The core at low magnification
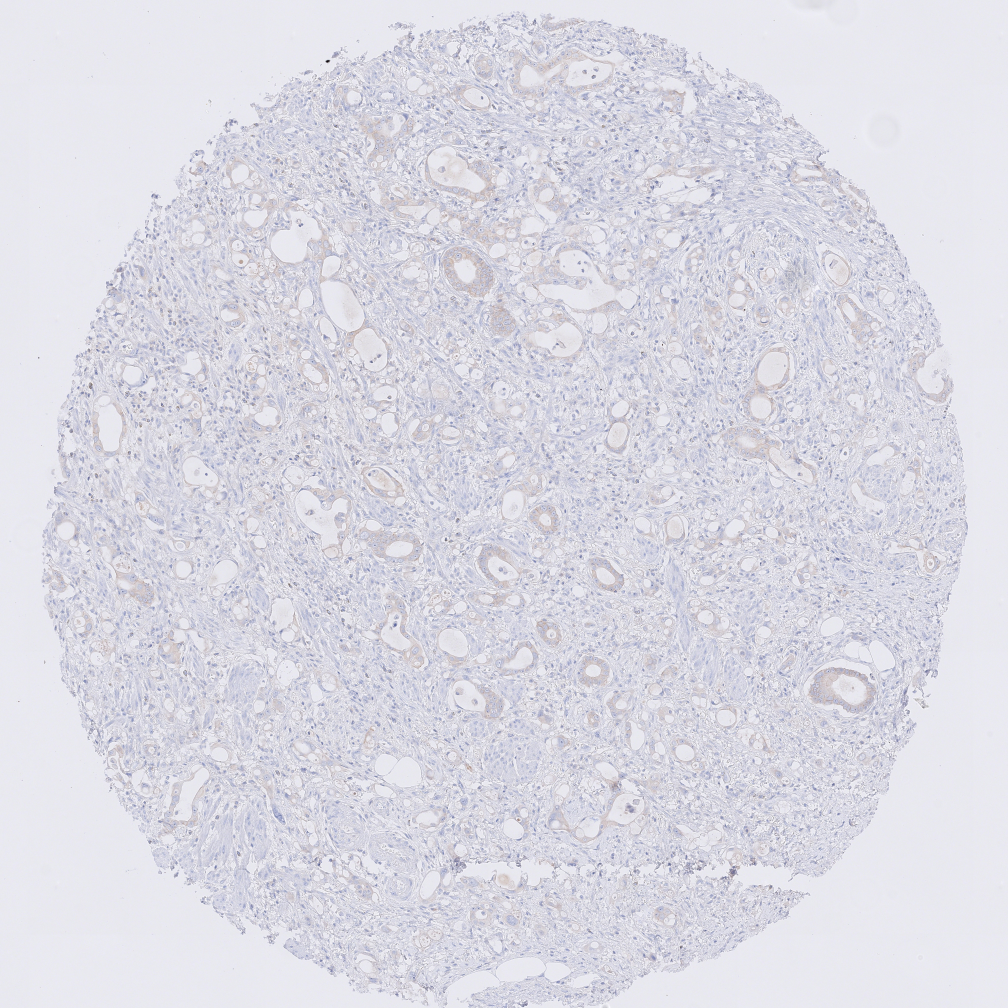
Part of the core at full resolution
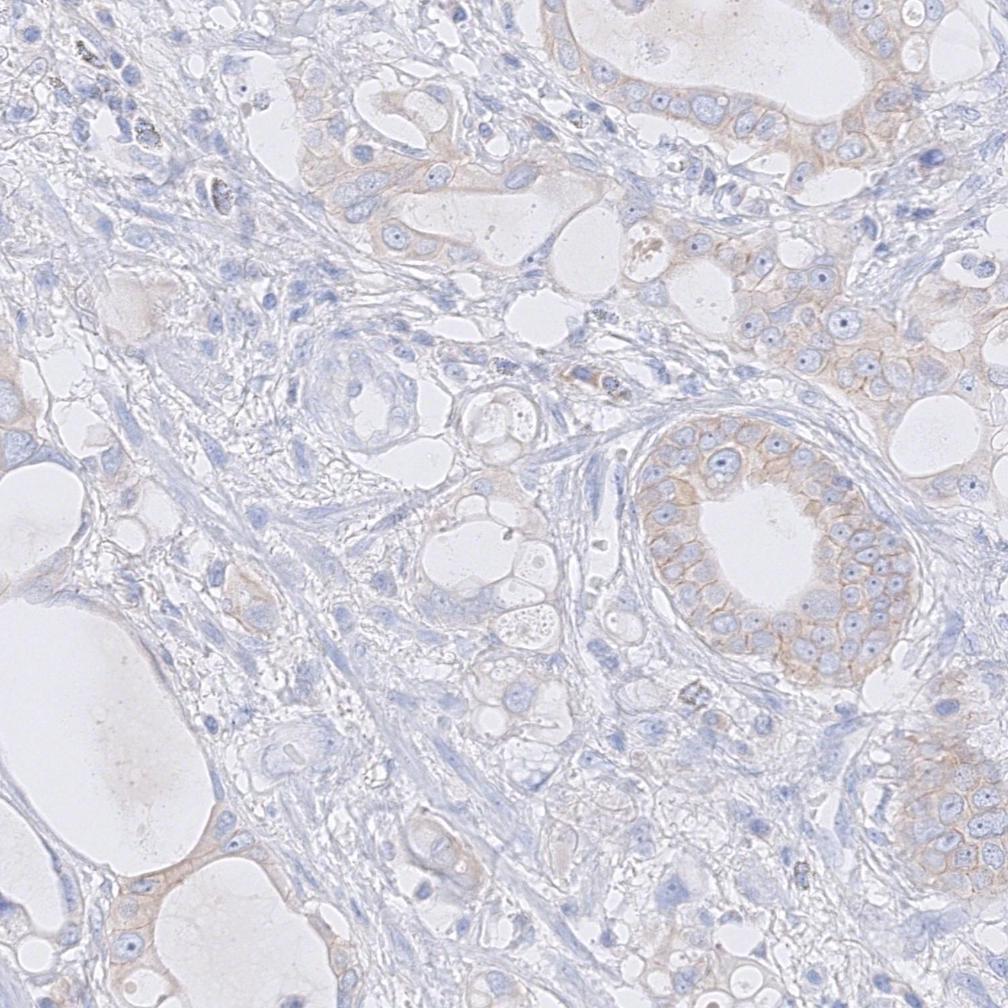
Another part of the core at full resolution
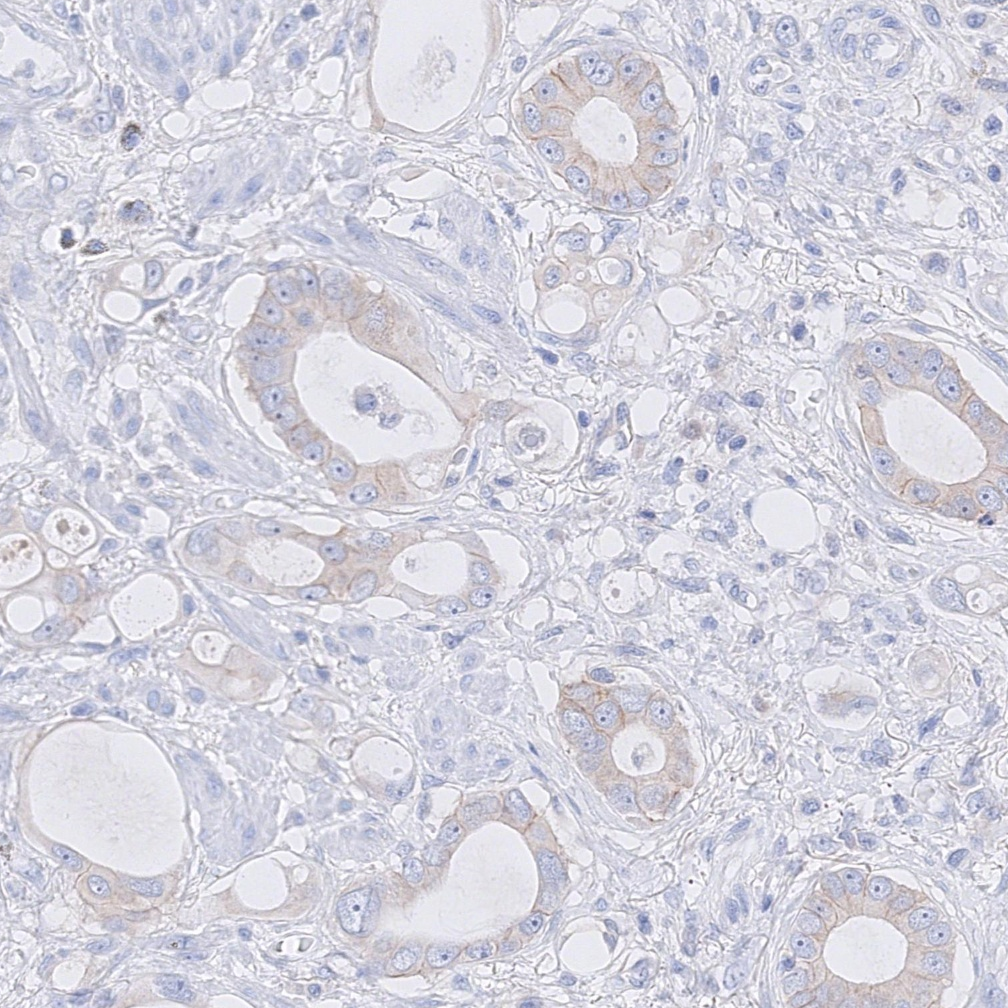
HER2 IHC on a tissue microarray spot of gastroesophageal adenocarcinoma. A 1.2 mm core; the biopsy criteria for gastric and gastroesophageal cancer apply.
{"her2_status": "negative"}